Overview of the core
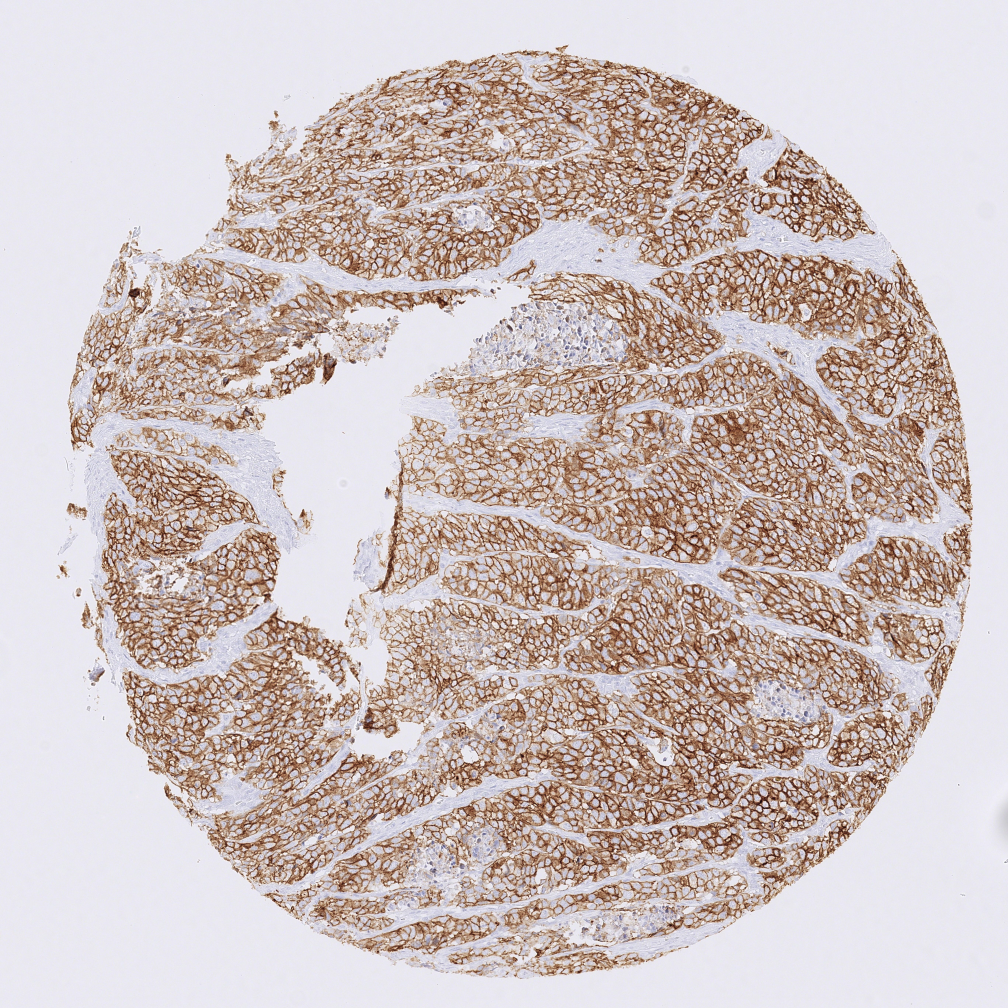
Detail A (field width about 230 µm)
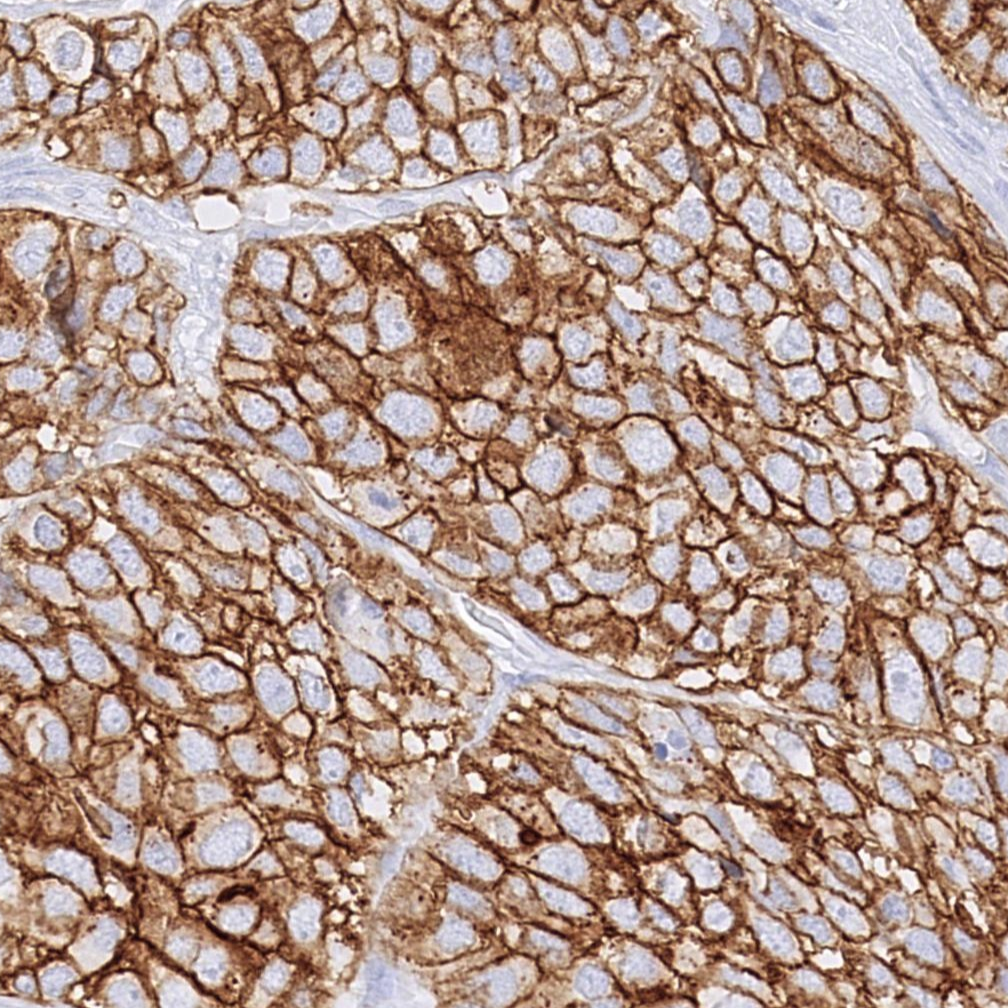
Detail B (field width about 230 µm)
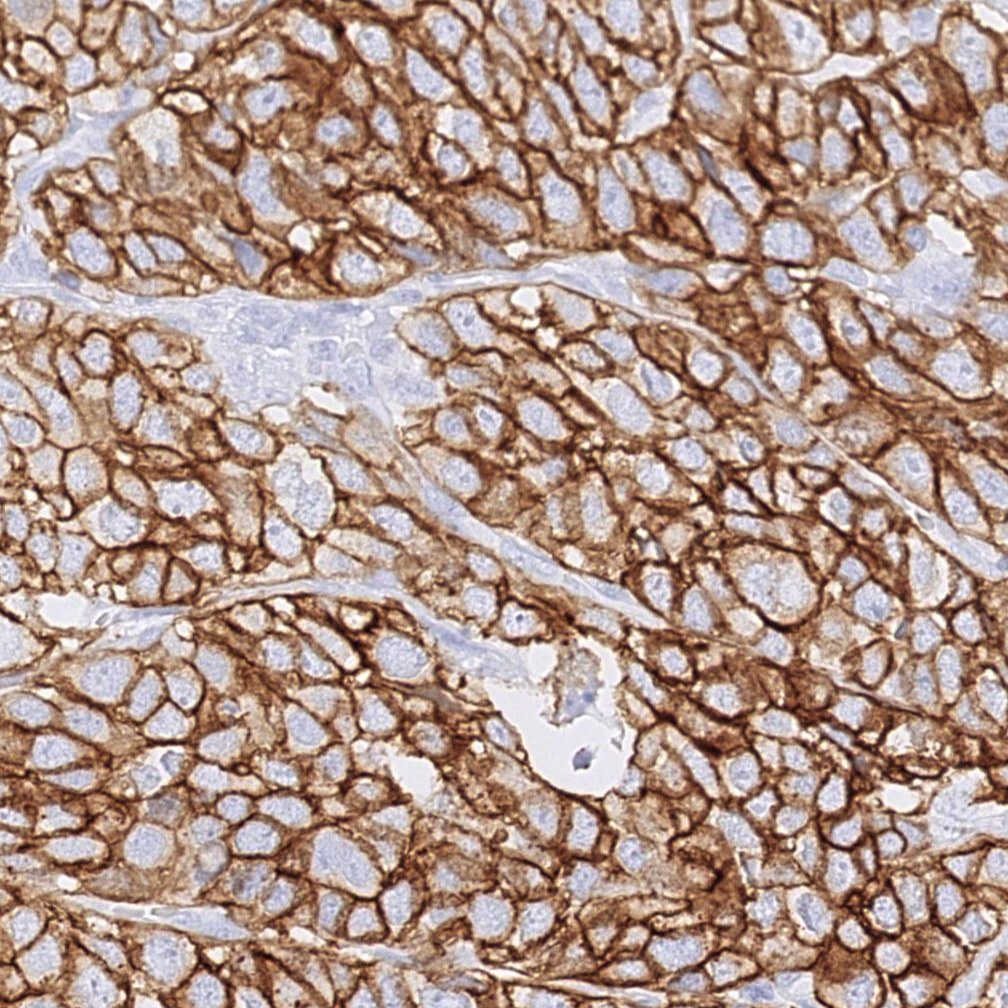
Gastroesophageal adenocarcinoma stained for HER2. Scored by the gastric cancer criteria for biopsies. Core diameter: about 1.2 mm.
HER2 score: 3+
Interpretation: positive